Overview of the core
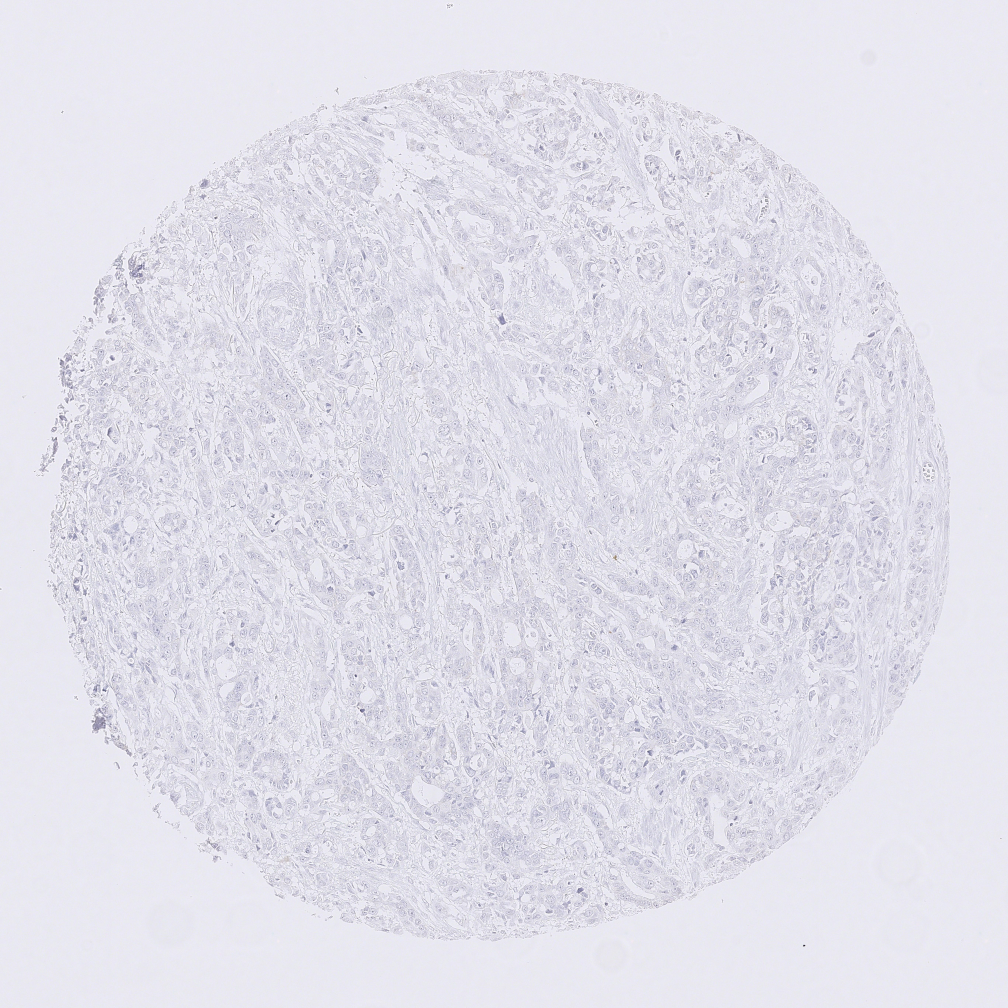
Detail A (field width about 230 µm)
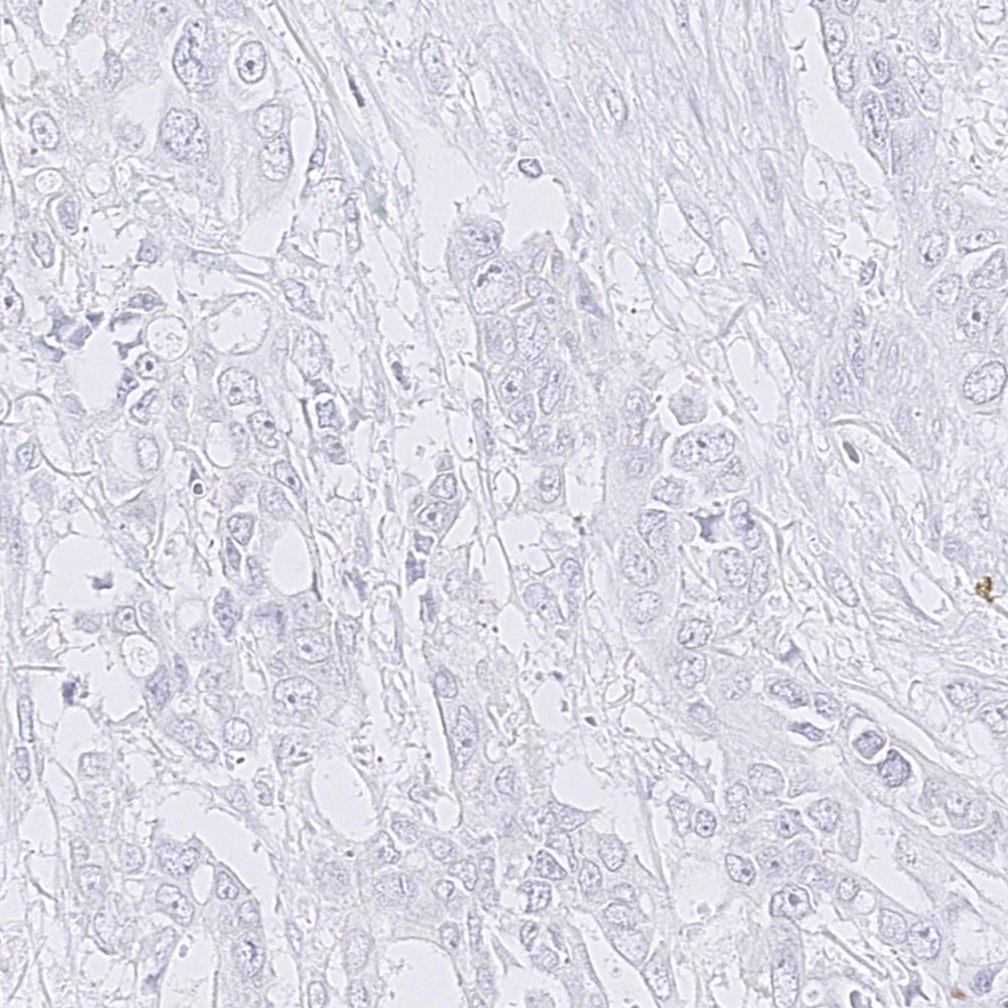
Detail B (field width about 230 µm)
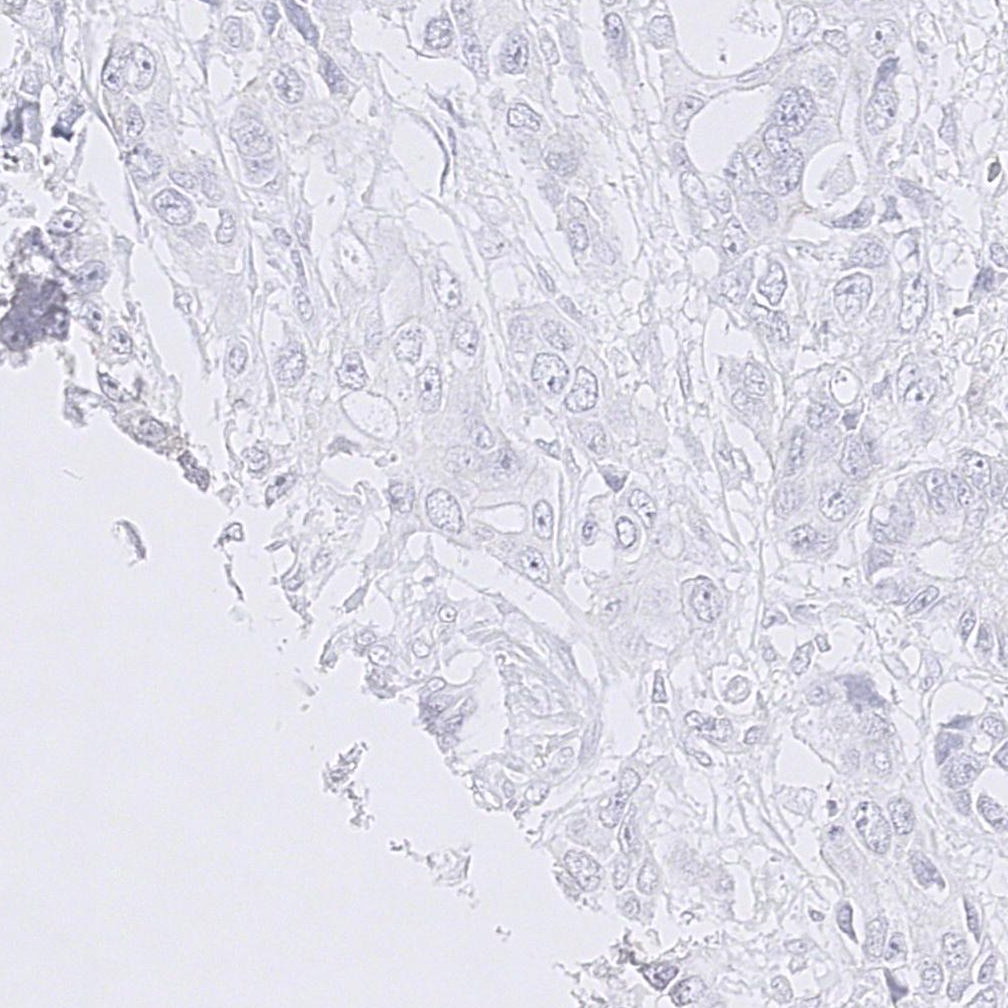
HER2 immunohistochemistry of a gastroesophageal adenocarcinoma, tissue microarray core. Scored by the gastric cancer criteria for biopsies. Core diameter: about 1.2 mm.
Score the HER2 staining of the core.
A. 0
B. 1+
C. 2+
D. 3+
A. 0